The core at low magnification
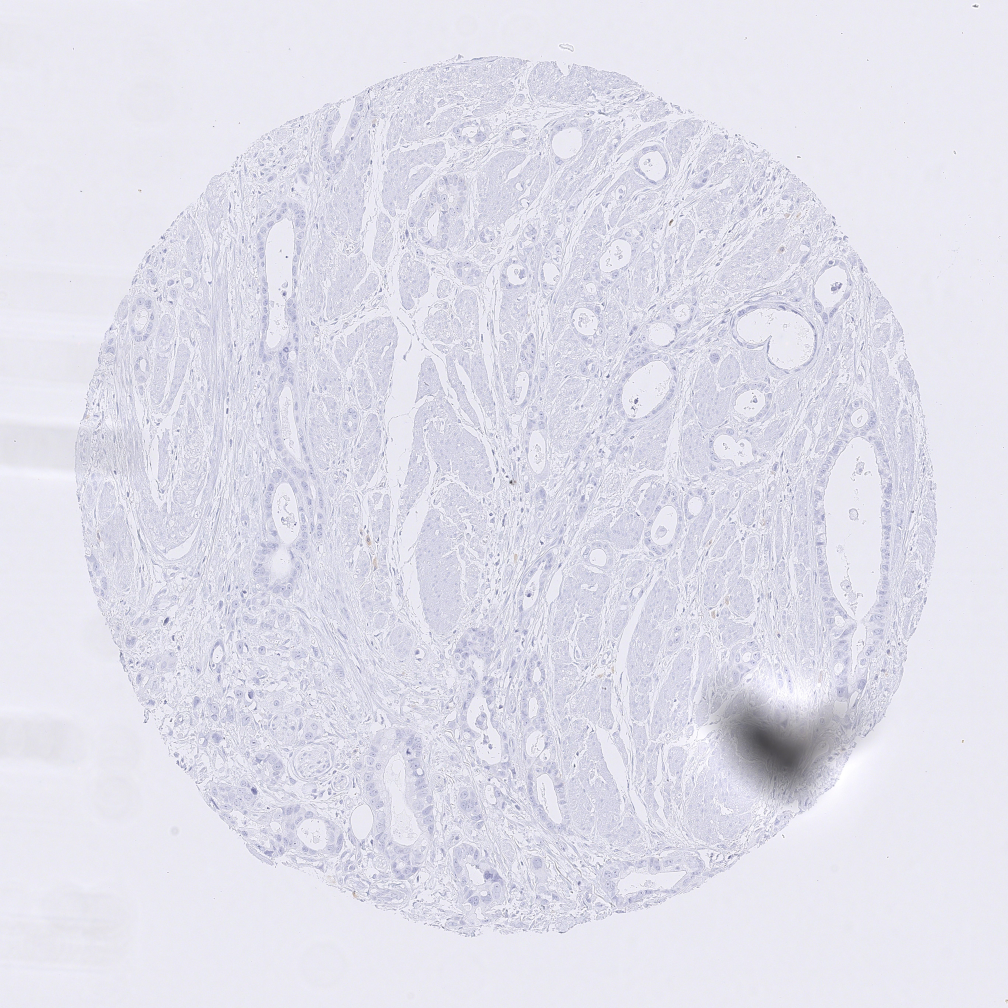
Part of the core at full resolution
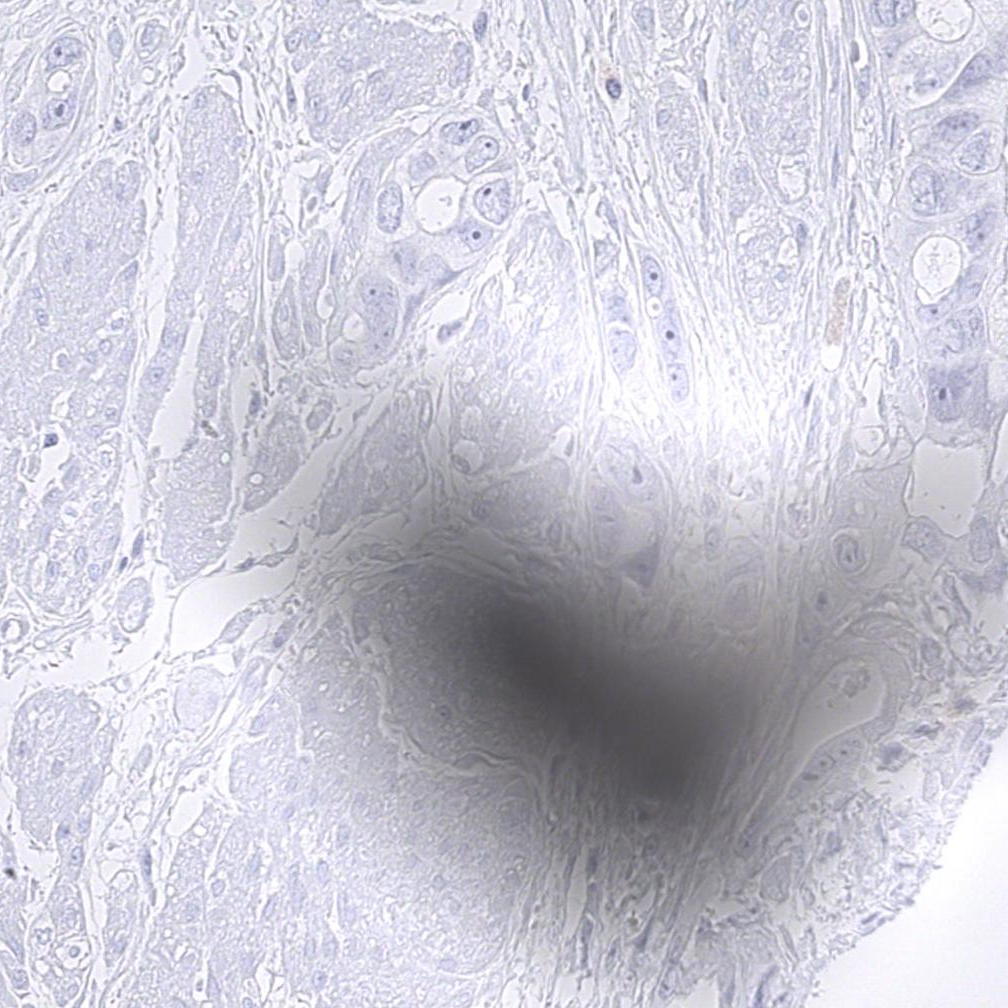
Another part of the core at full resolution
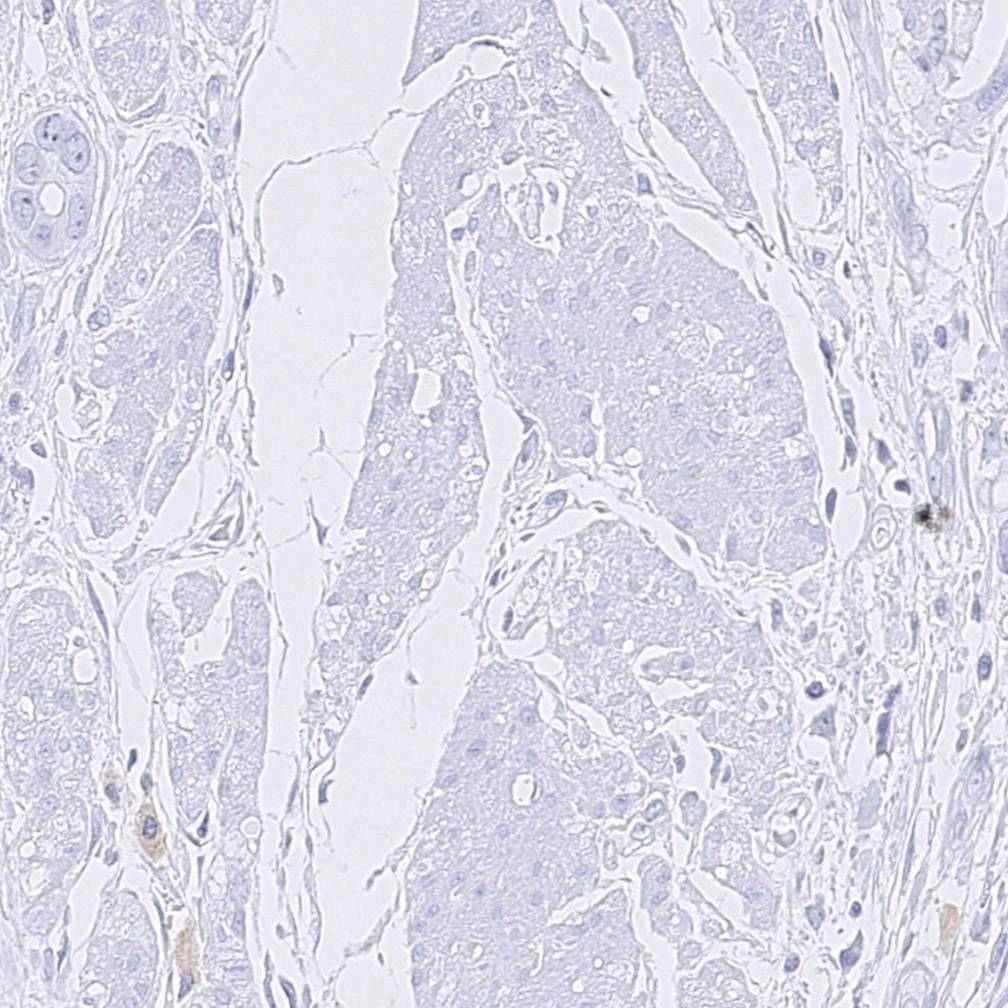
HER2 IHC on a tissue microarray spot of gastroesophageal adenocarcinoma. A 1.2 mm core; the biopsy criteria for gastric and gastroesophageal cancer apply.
HER2 score: 0
Interpretation: negative